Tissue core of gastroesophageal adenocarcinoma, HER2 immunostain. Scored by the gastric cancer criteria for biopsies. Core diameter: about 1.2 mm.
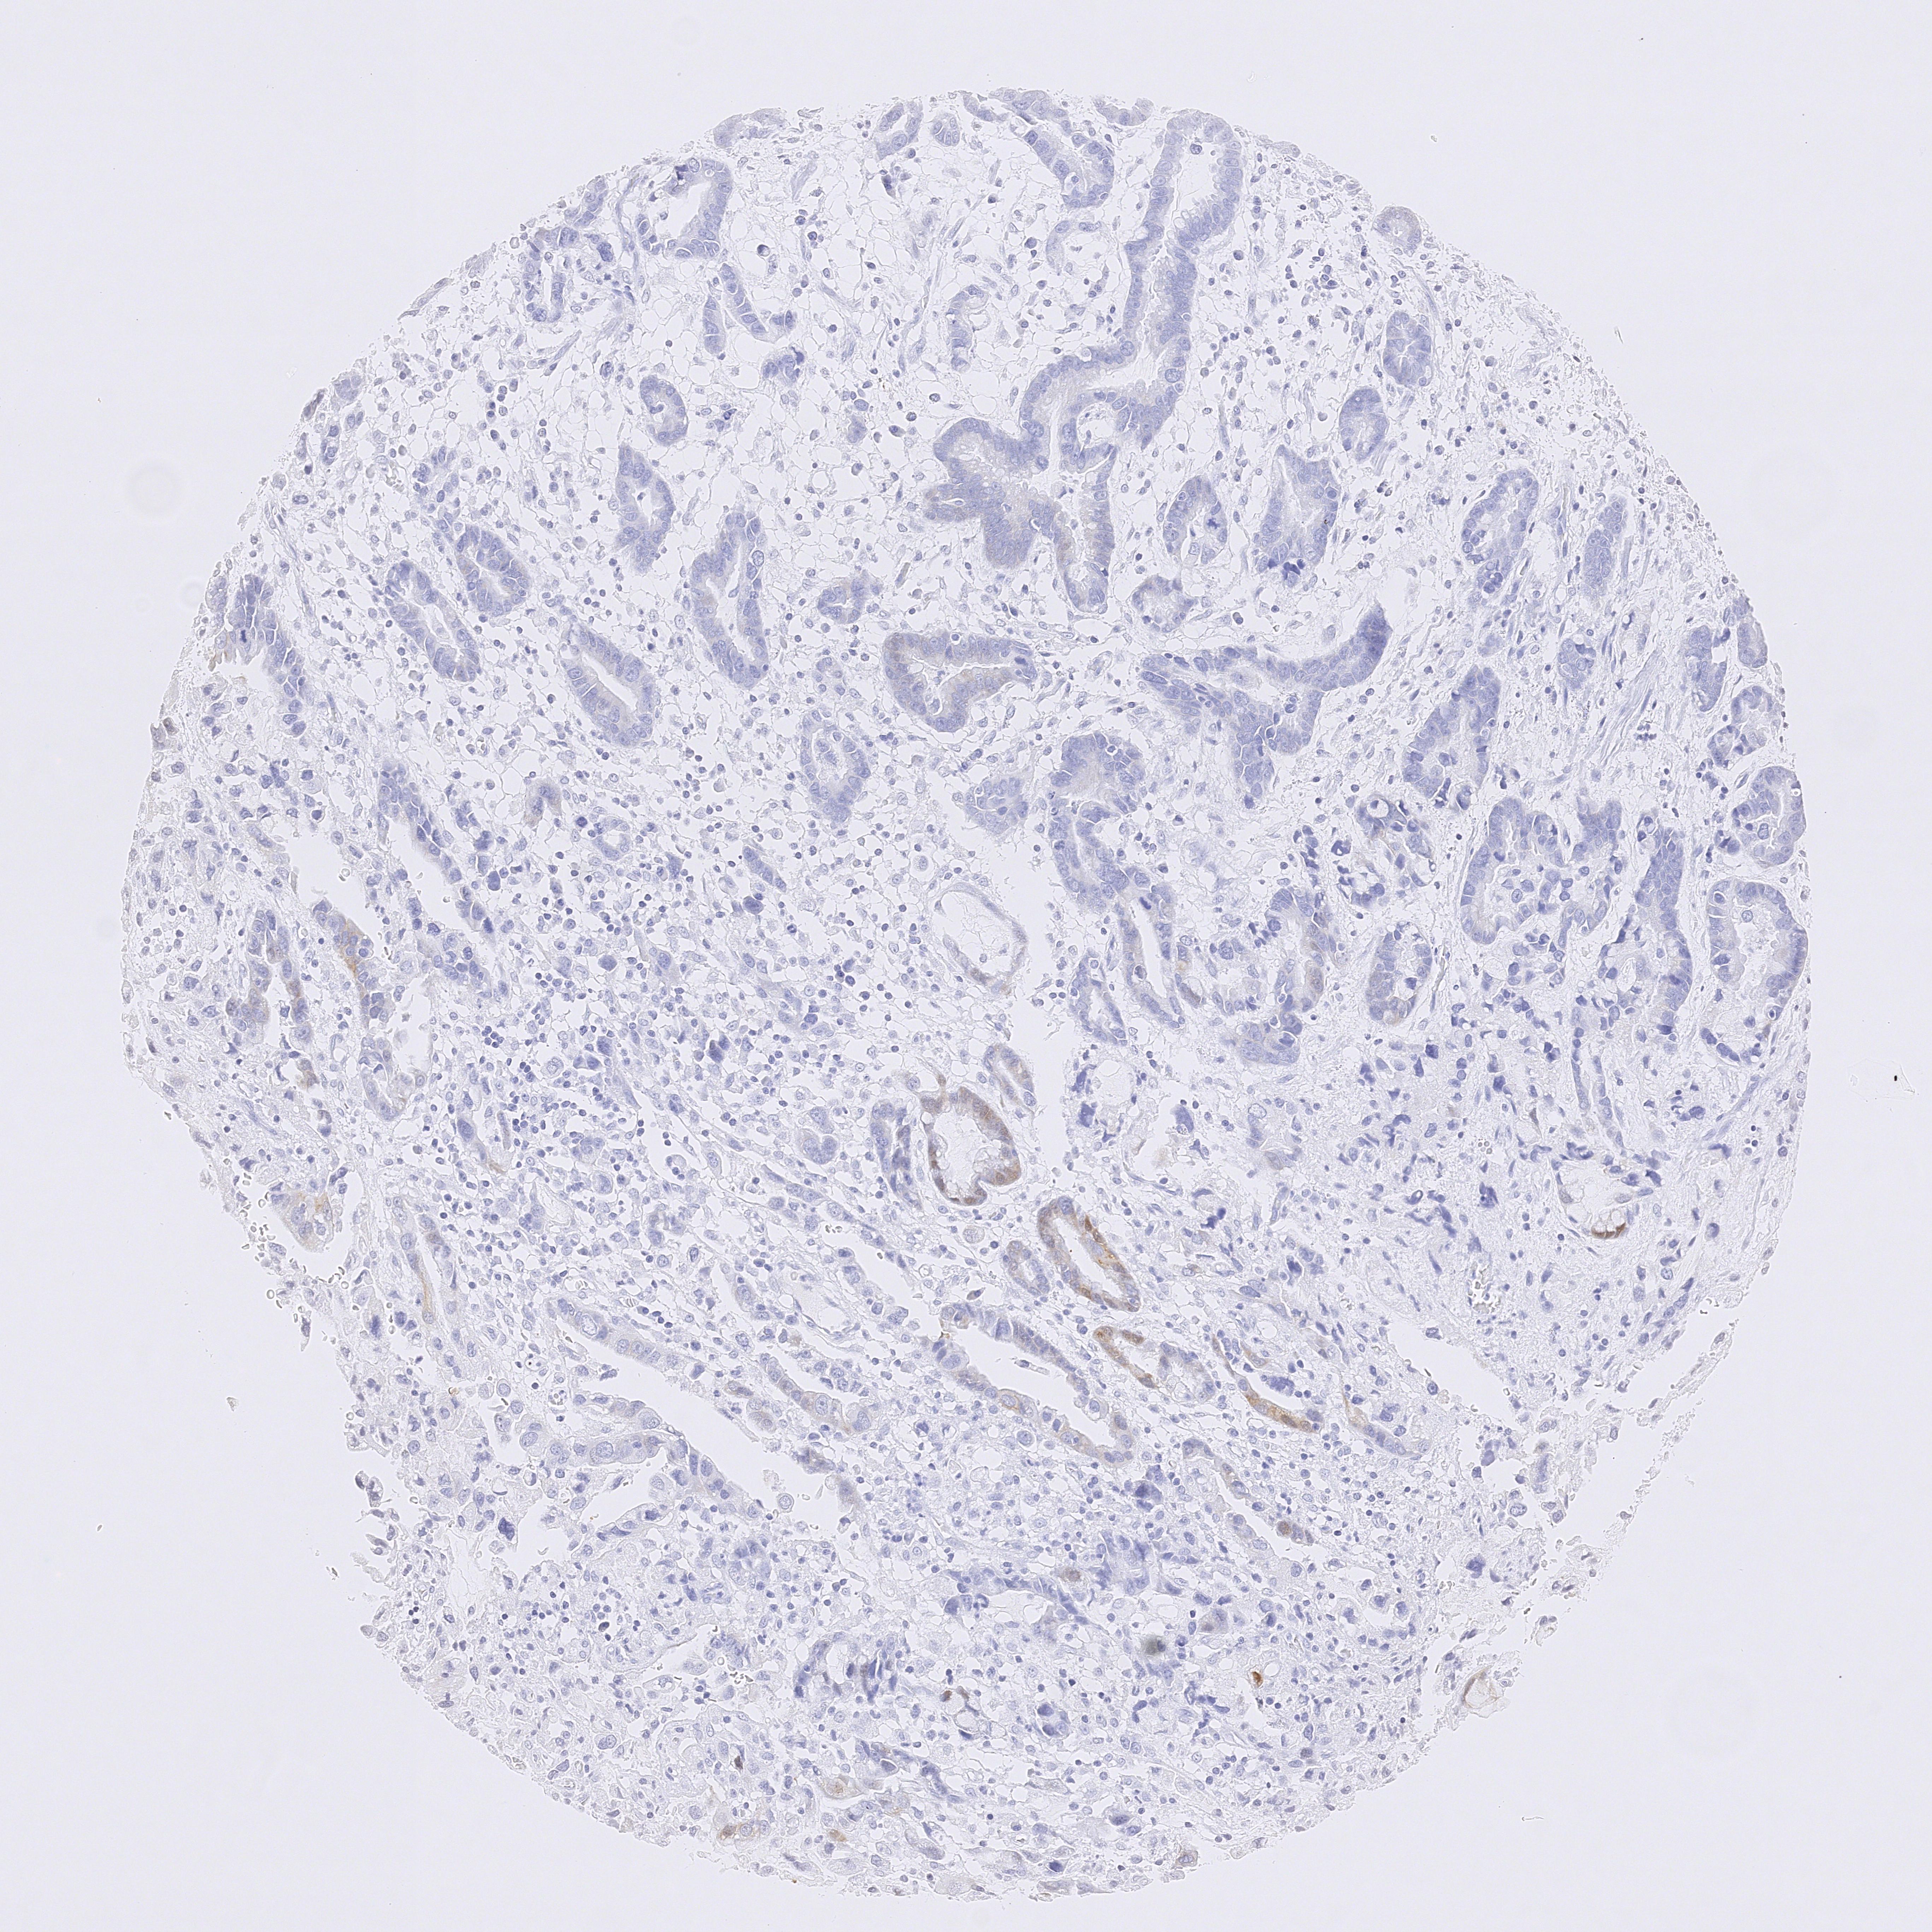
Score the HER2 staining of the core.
Score 0, which is negative.